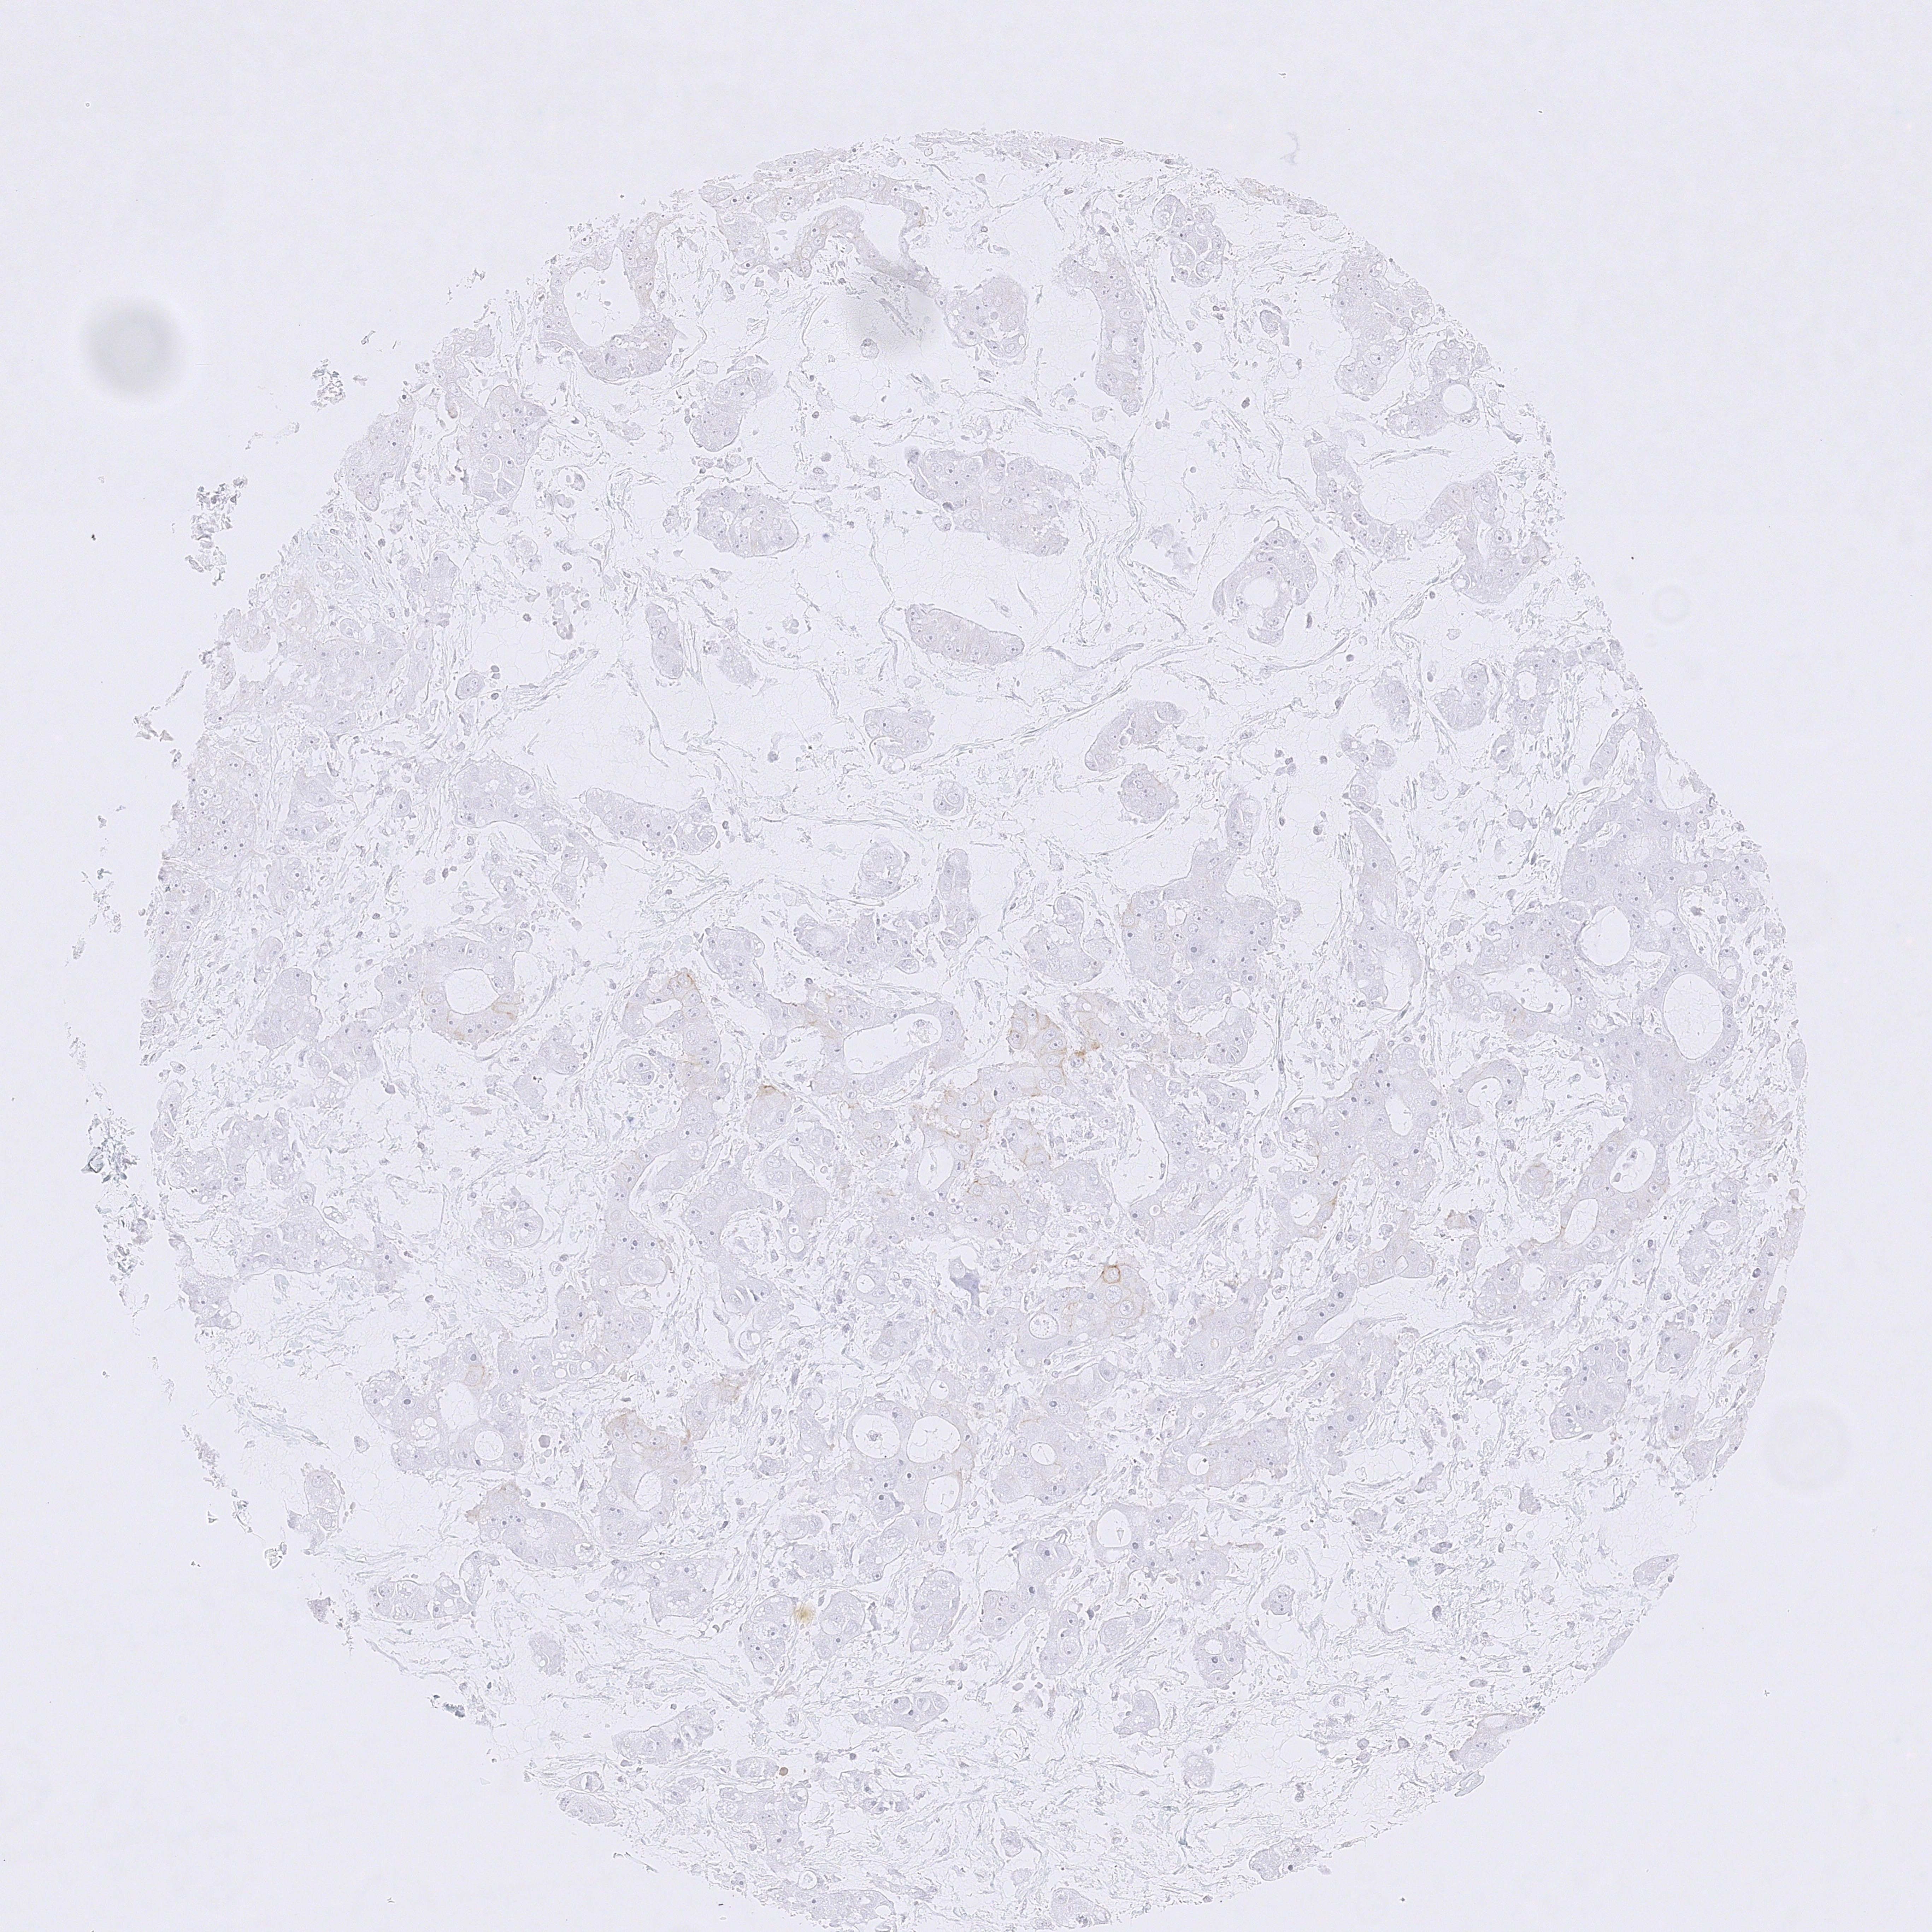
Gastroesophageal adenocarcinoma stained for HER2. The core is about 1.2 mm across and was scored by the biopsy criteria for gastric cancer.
IHC score 0, negative.